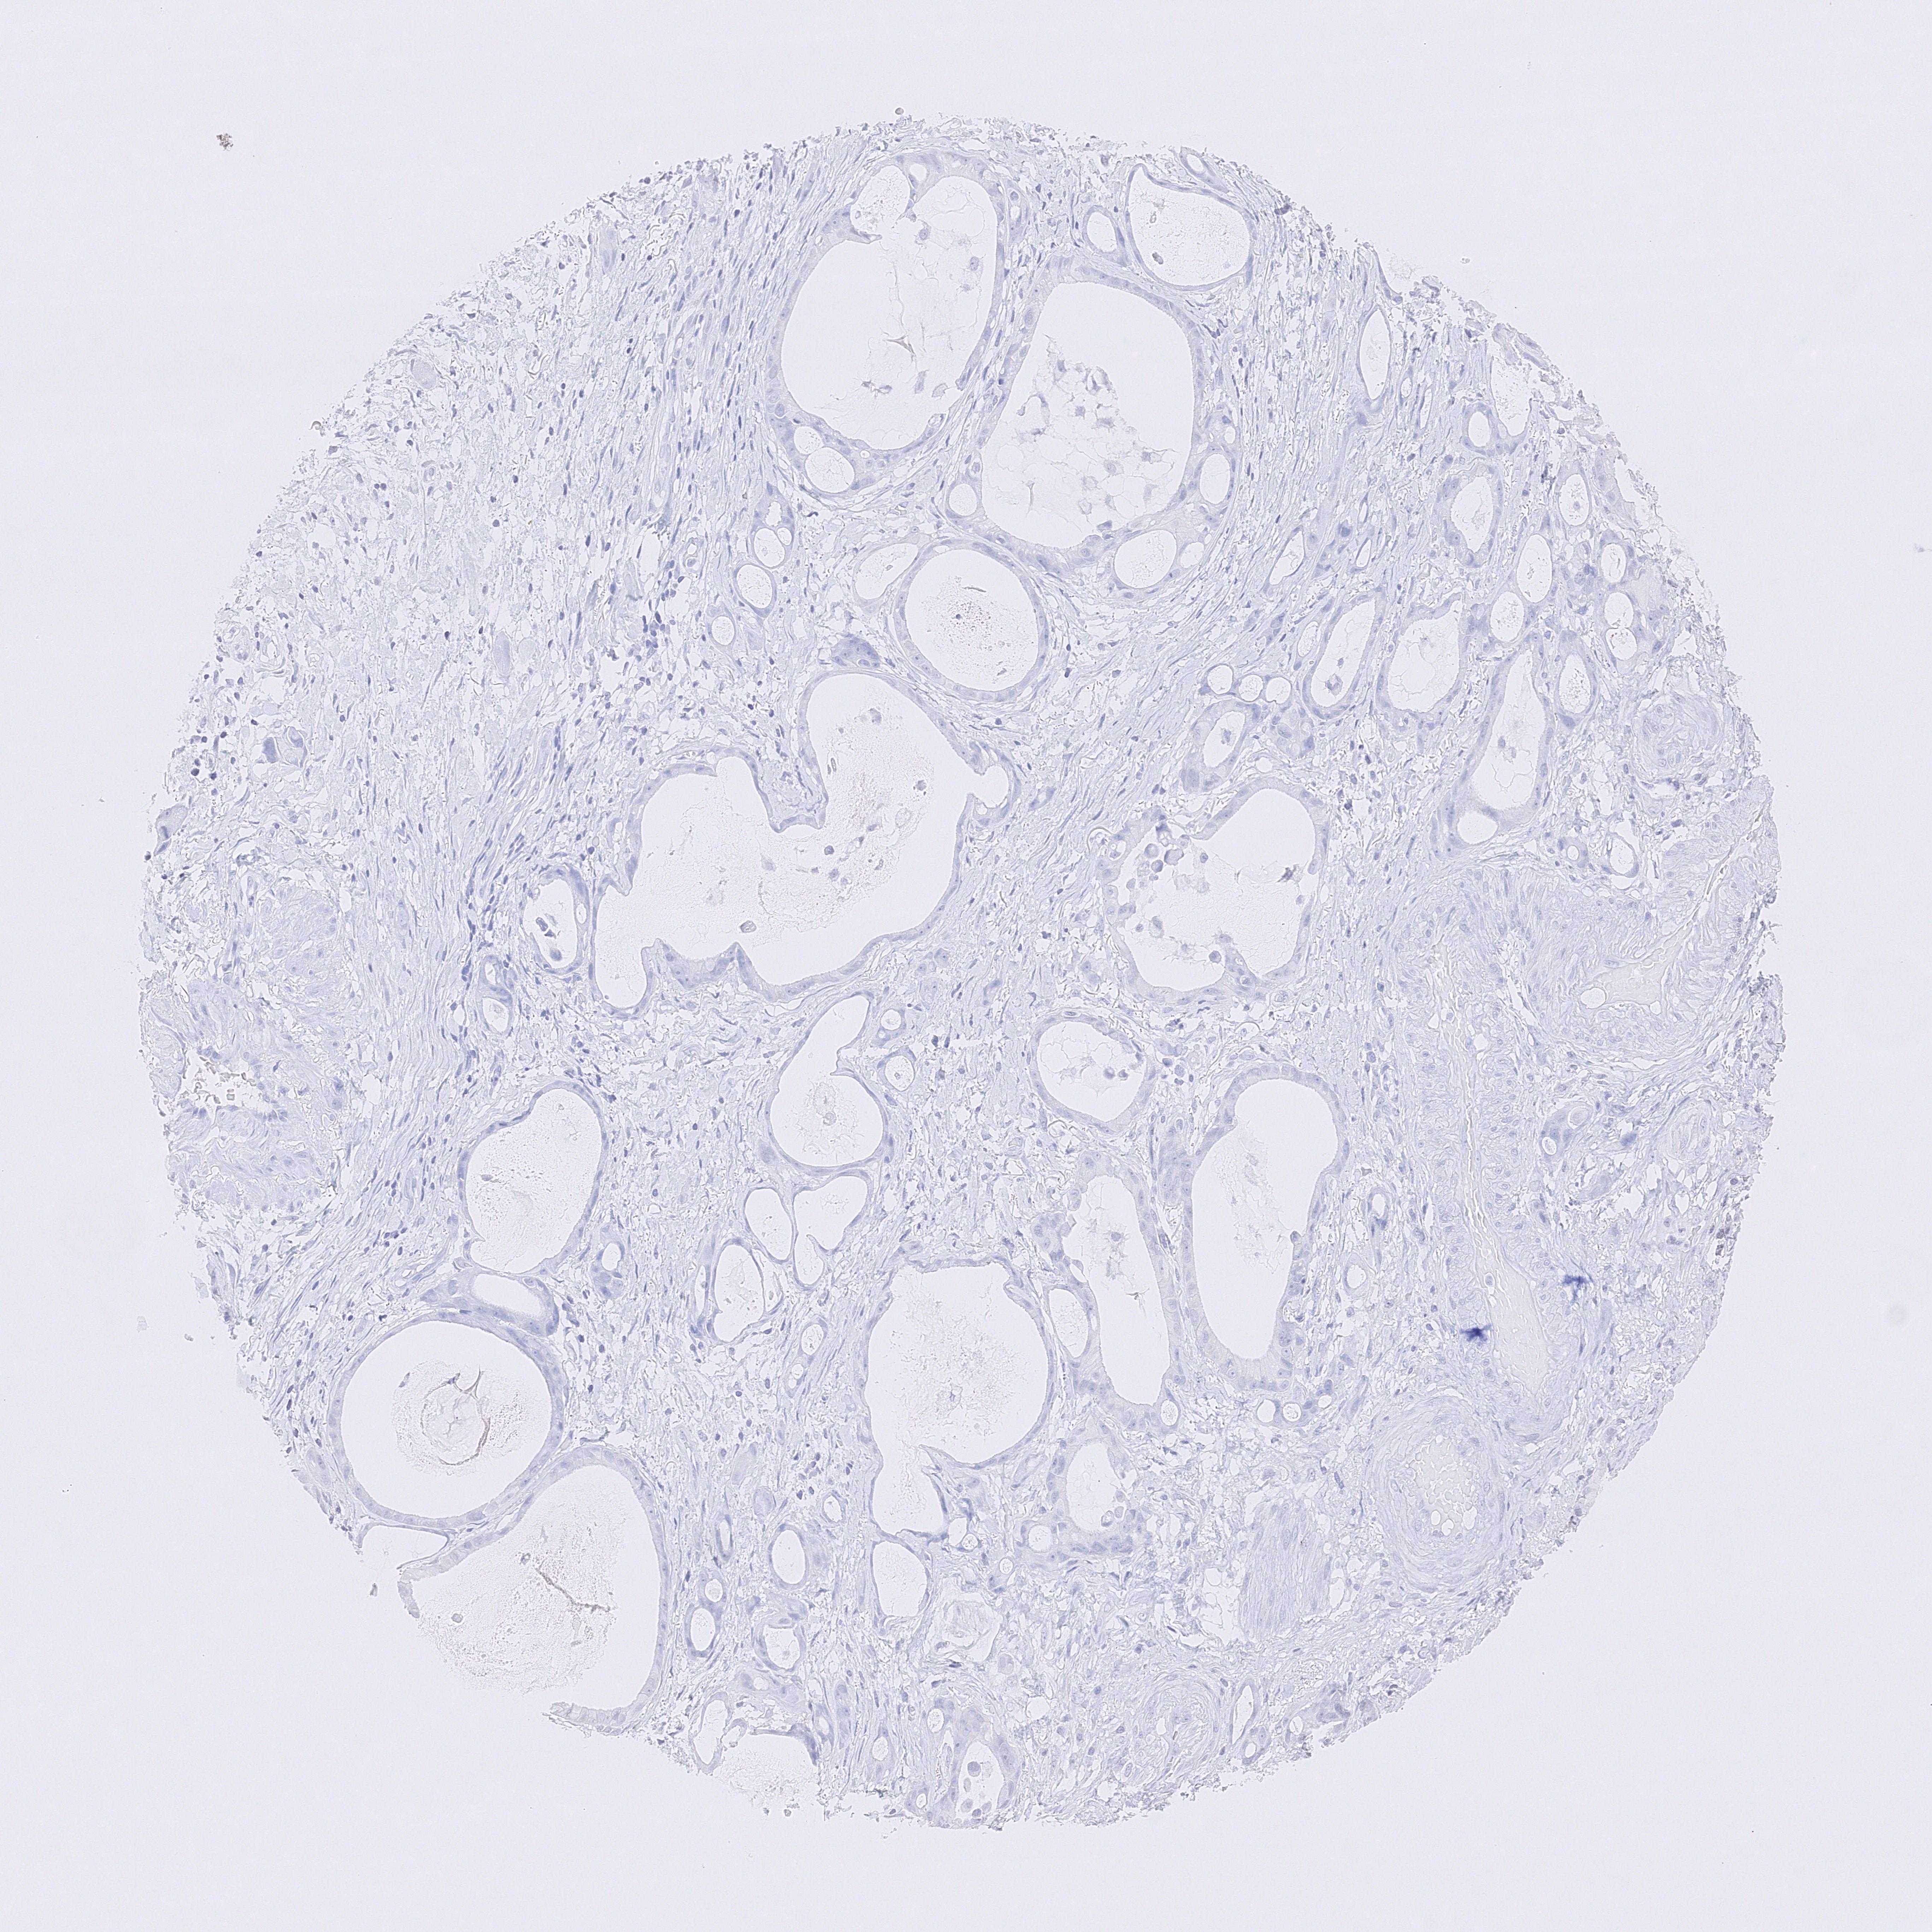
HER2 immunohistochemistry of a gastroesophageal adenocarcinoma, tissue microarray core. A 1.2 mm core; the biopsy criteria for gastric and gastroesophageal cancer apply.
HER2 score: 0
Interpretation: negative